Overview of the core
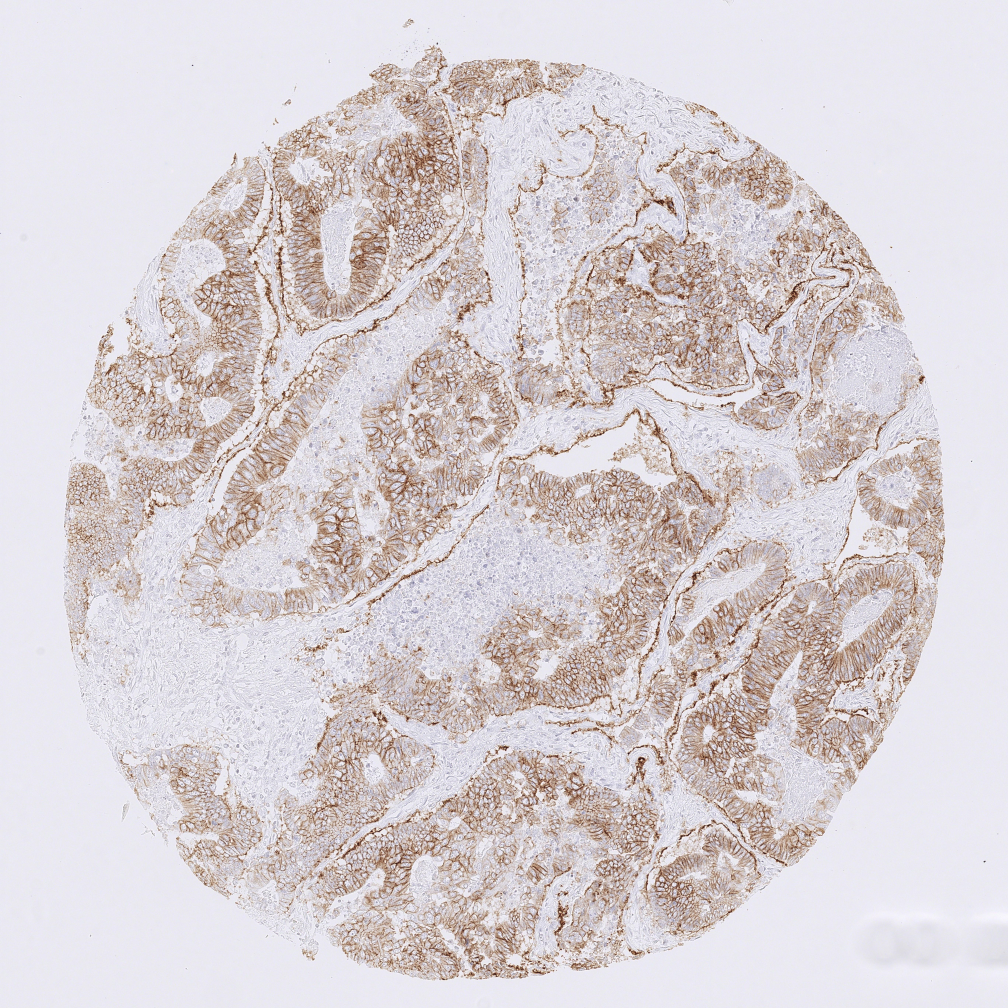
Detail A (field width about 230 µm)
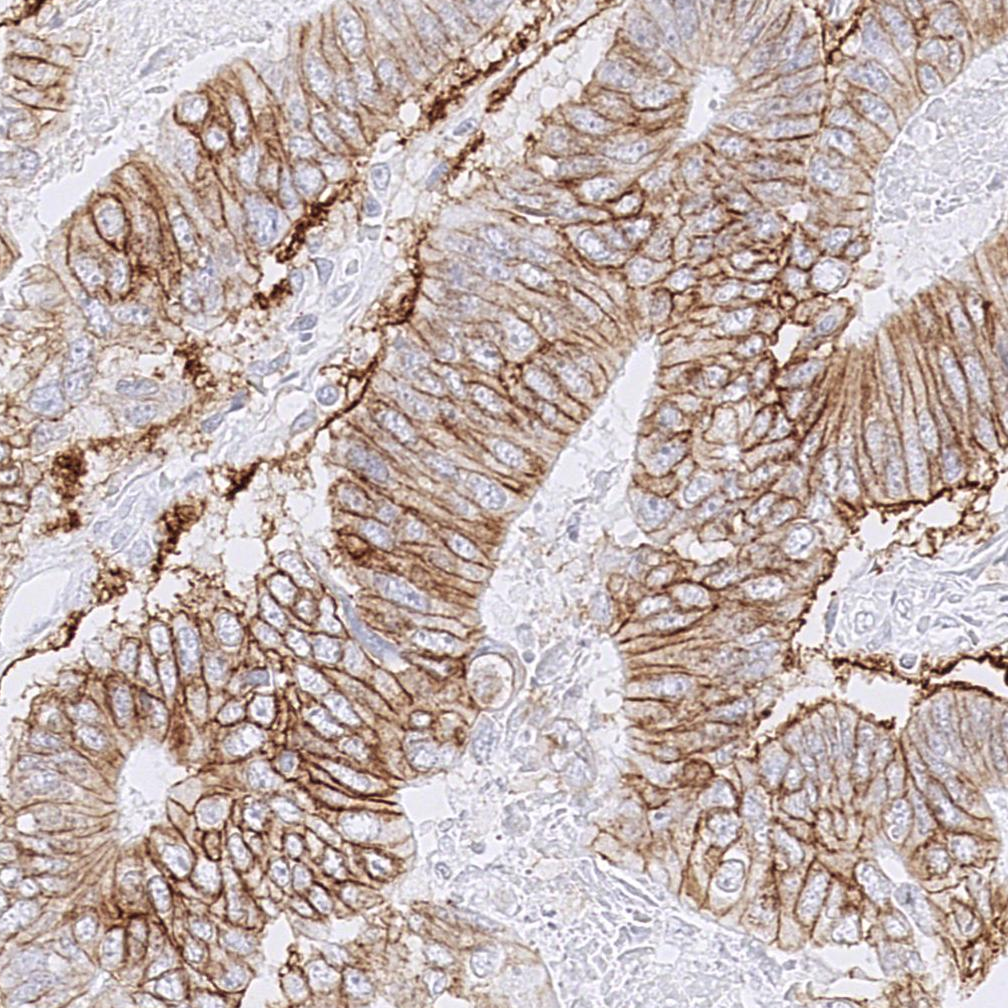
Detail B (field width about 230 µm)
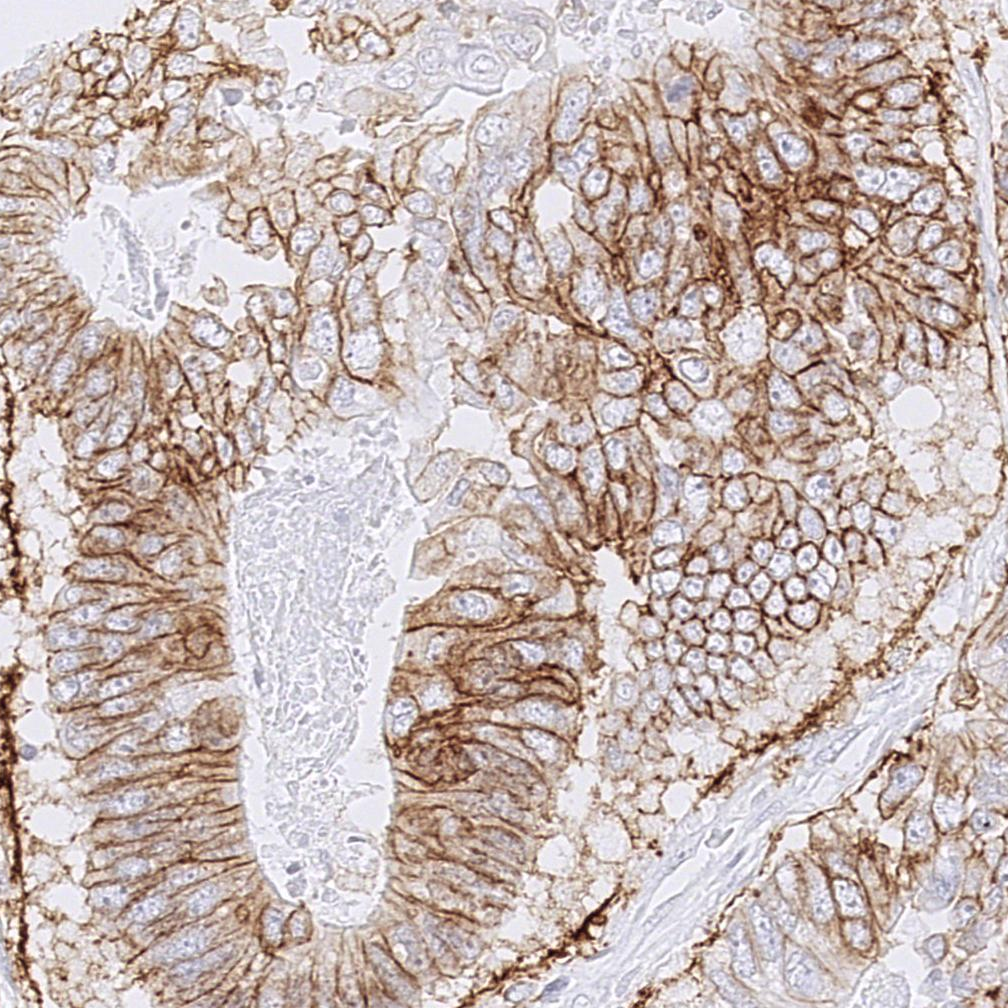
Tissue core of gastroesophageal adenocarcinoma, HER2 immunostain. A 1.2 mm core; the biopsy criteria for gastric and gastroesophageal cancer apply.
{"her2_score": "3+", "interpretation": "positive"}